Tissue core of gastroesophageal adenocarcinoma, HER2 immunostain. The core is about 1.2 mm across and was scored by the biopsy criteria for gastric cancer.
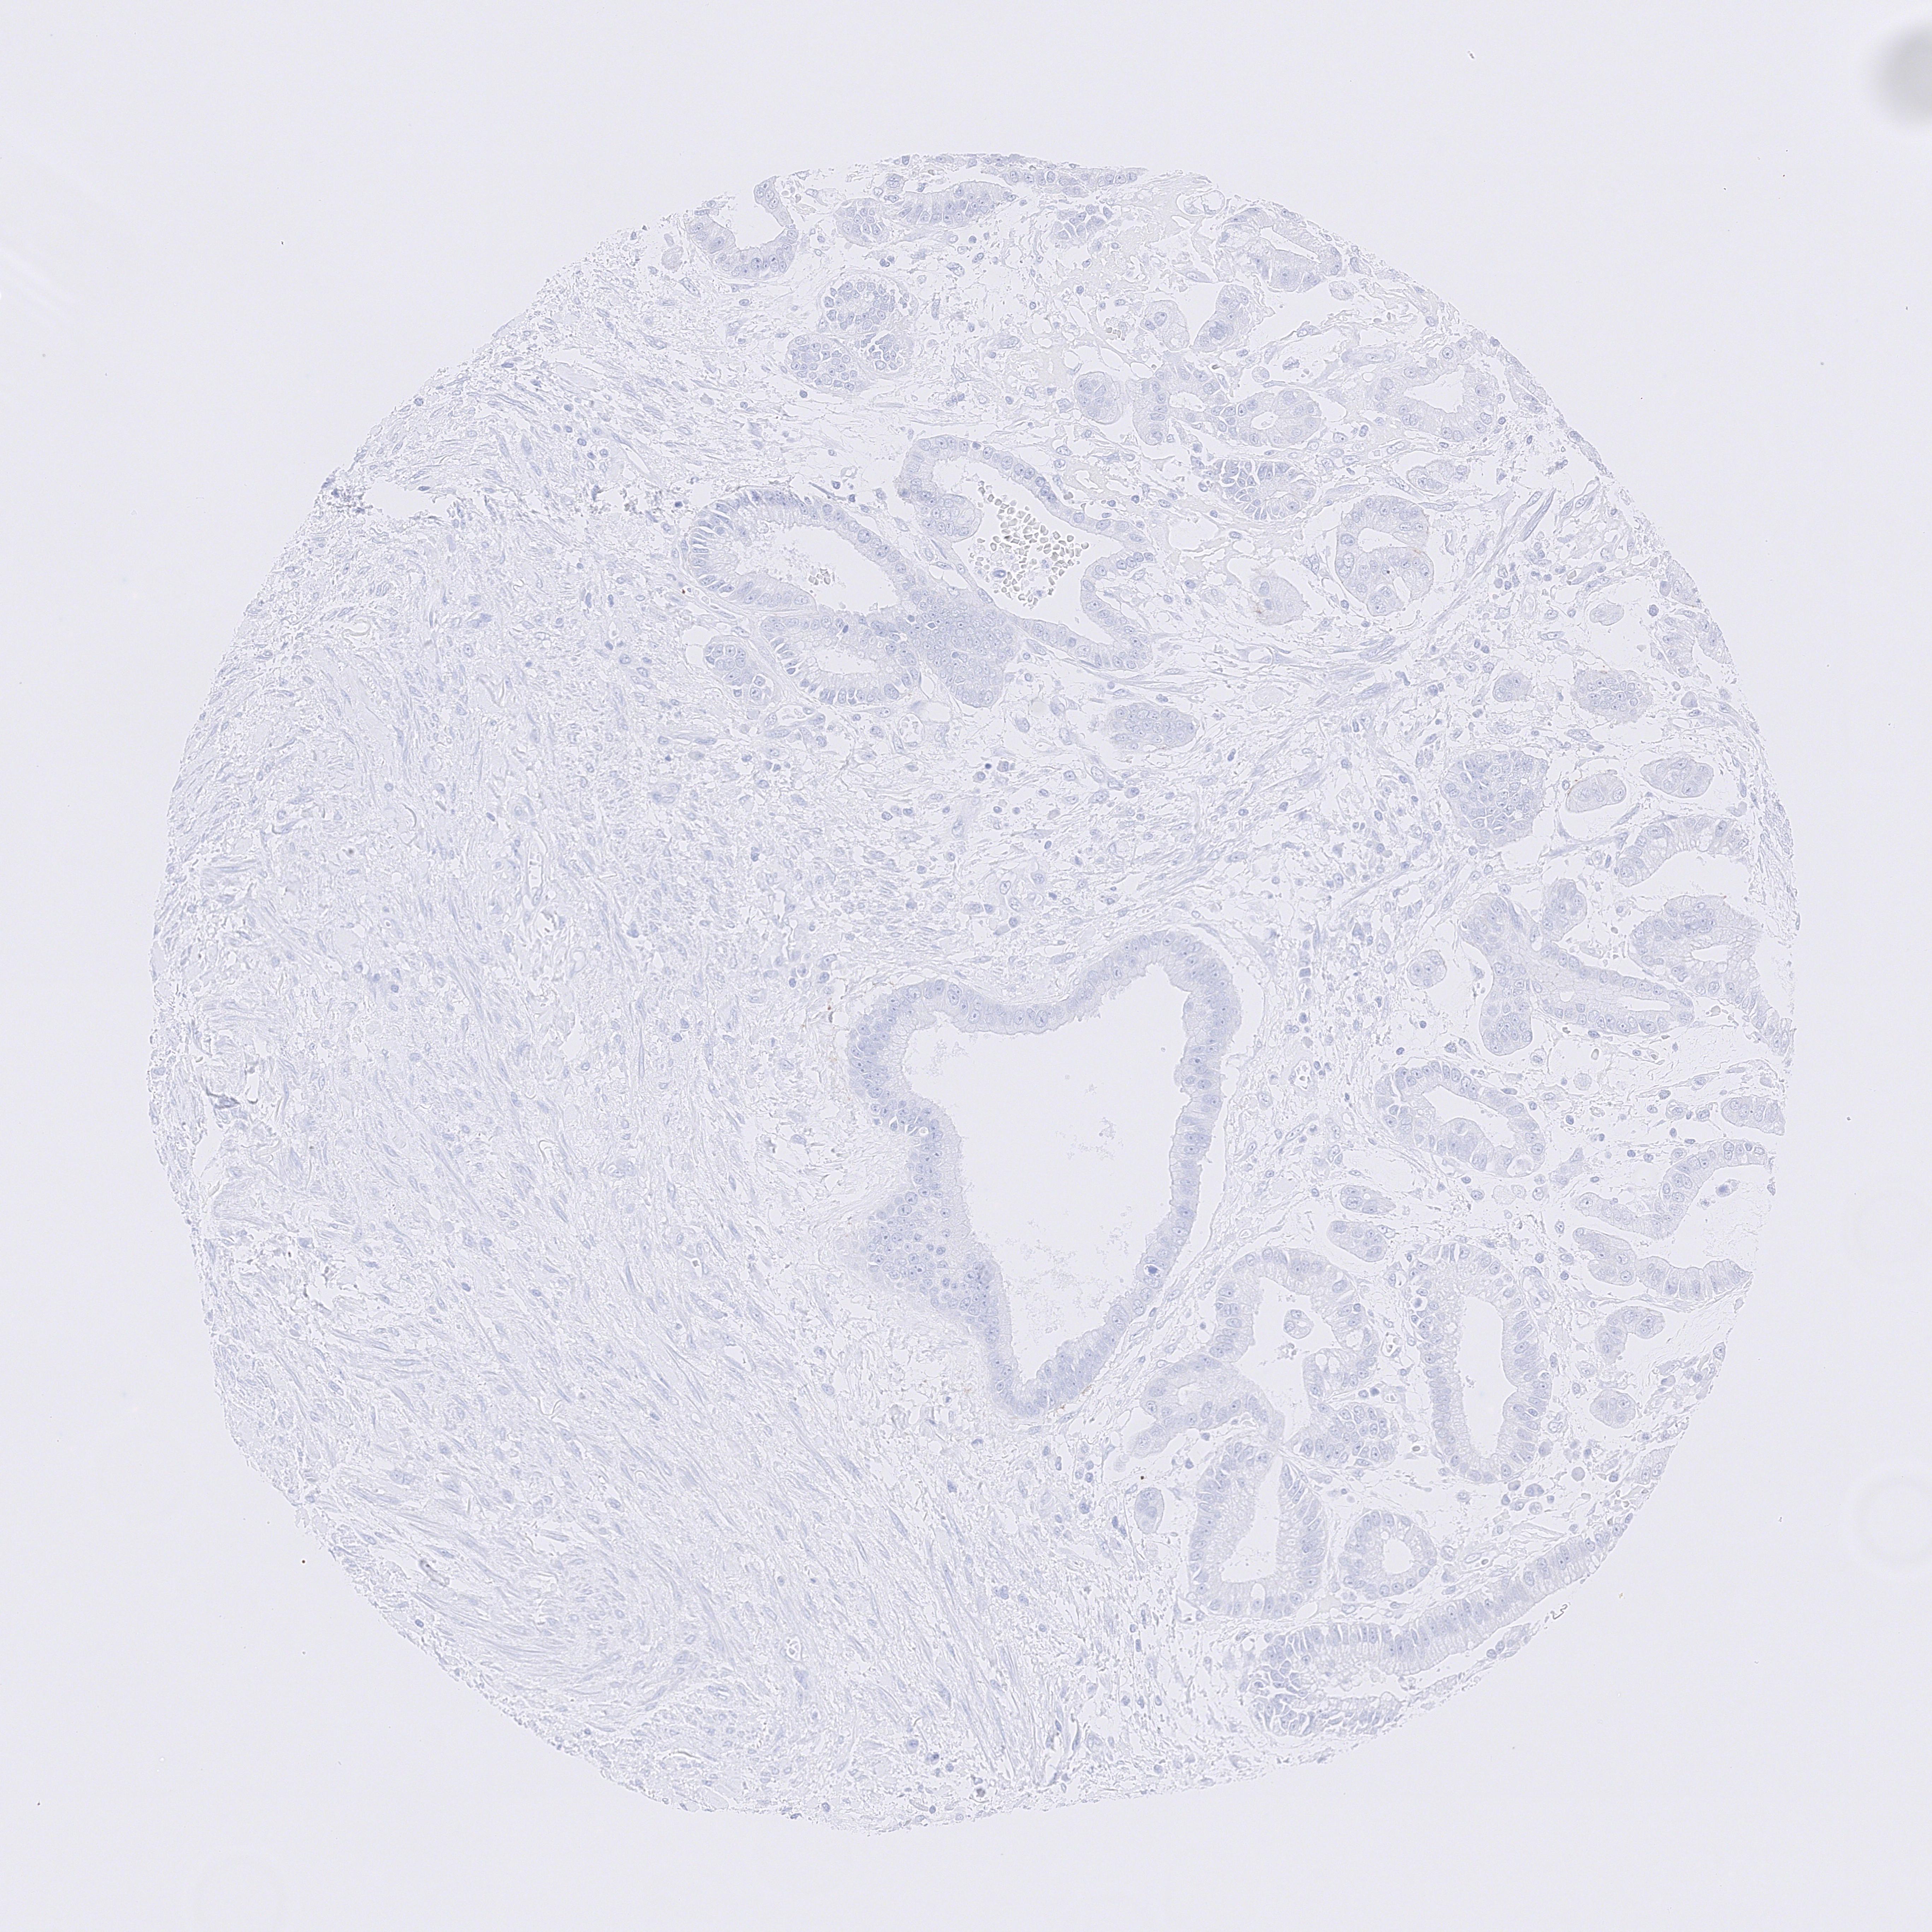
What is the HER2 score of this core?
IHC score 0, negative.